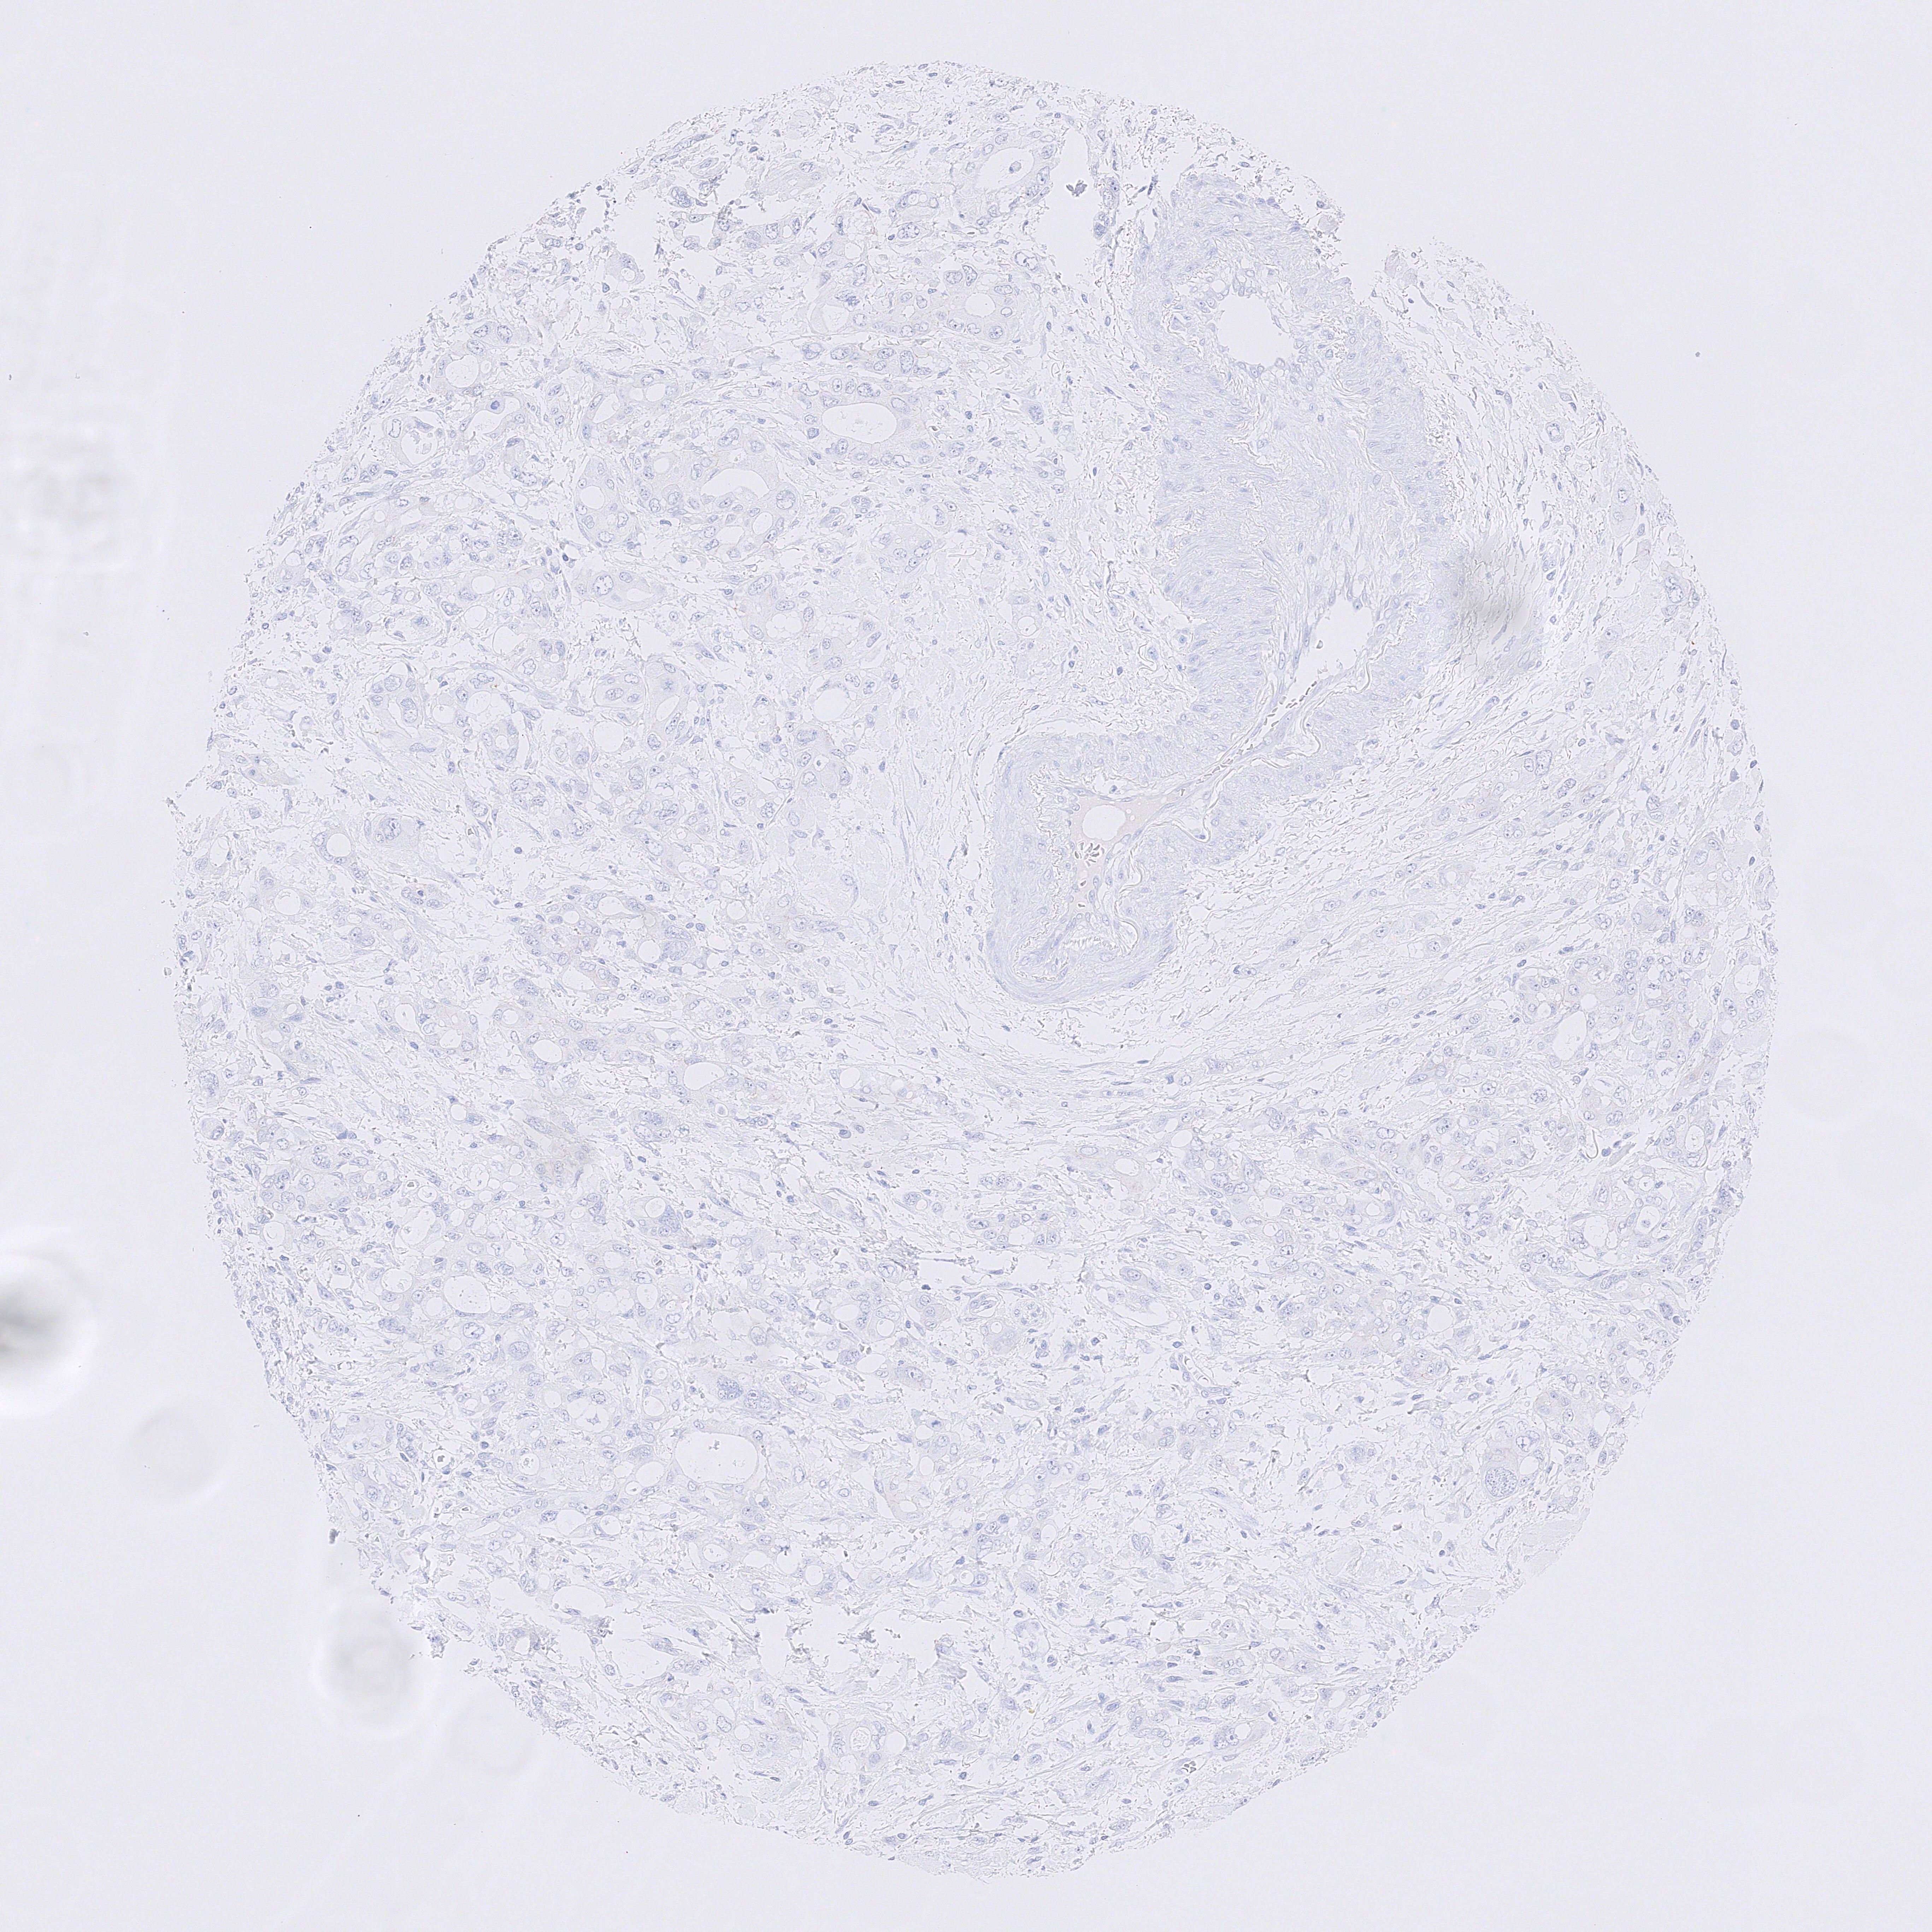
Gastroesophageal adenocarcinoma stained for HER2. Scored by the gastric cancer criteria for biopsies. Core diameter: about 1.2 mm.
HER2 score: 0, negative. This score means no group of 5 or more tumor cells with membrane staining.